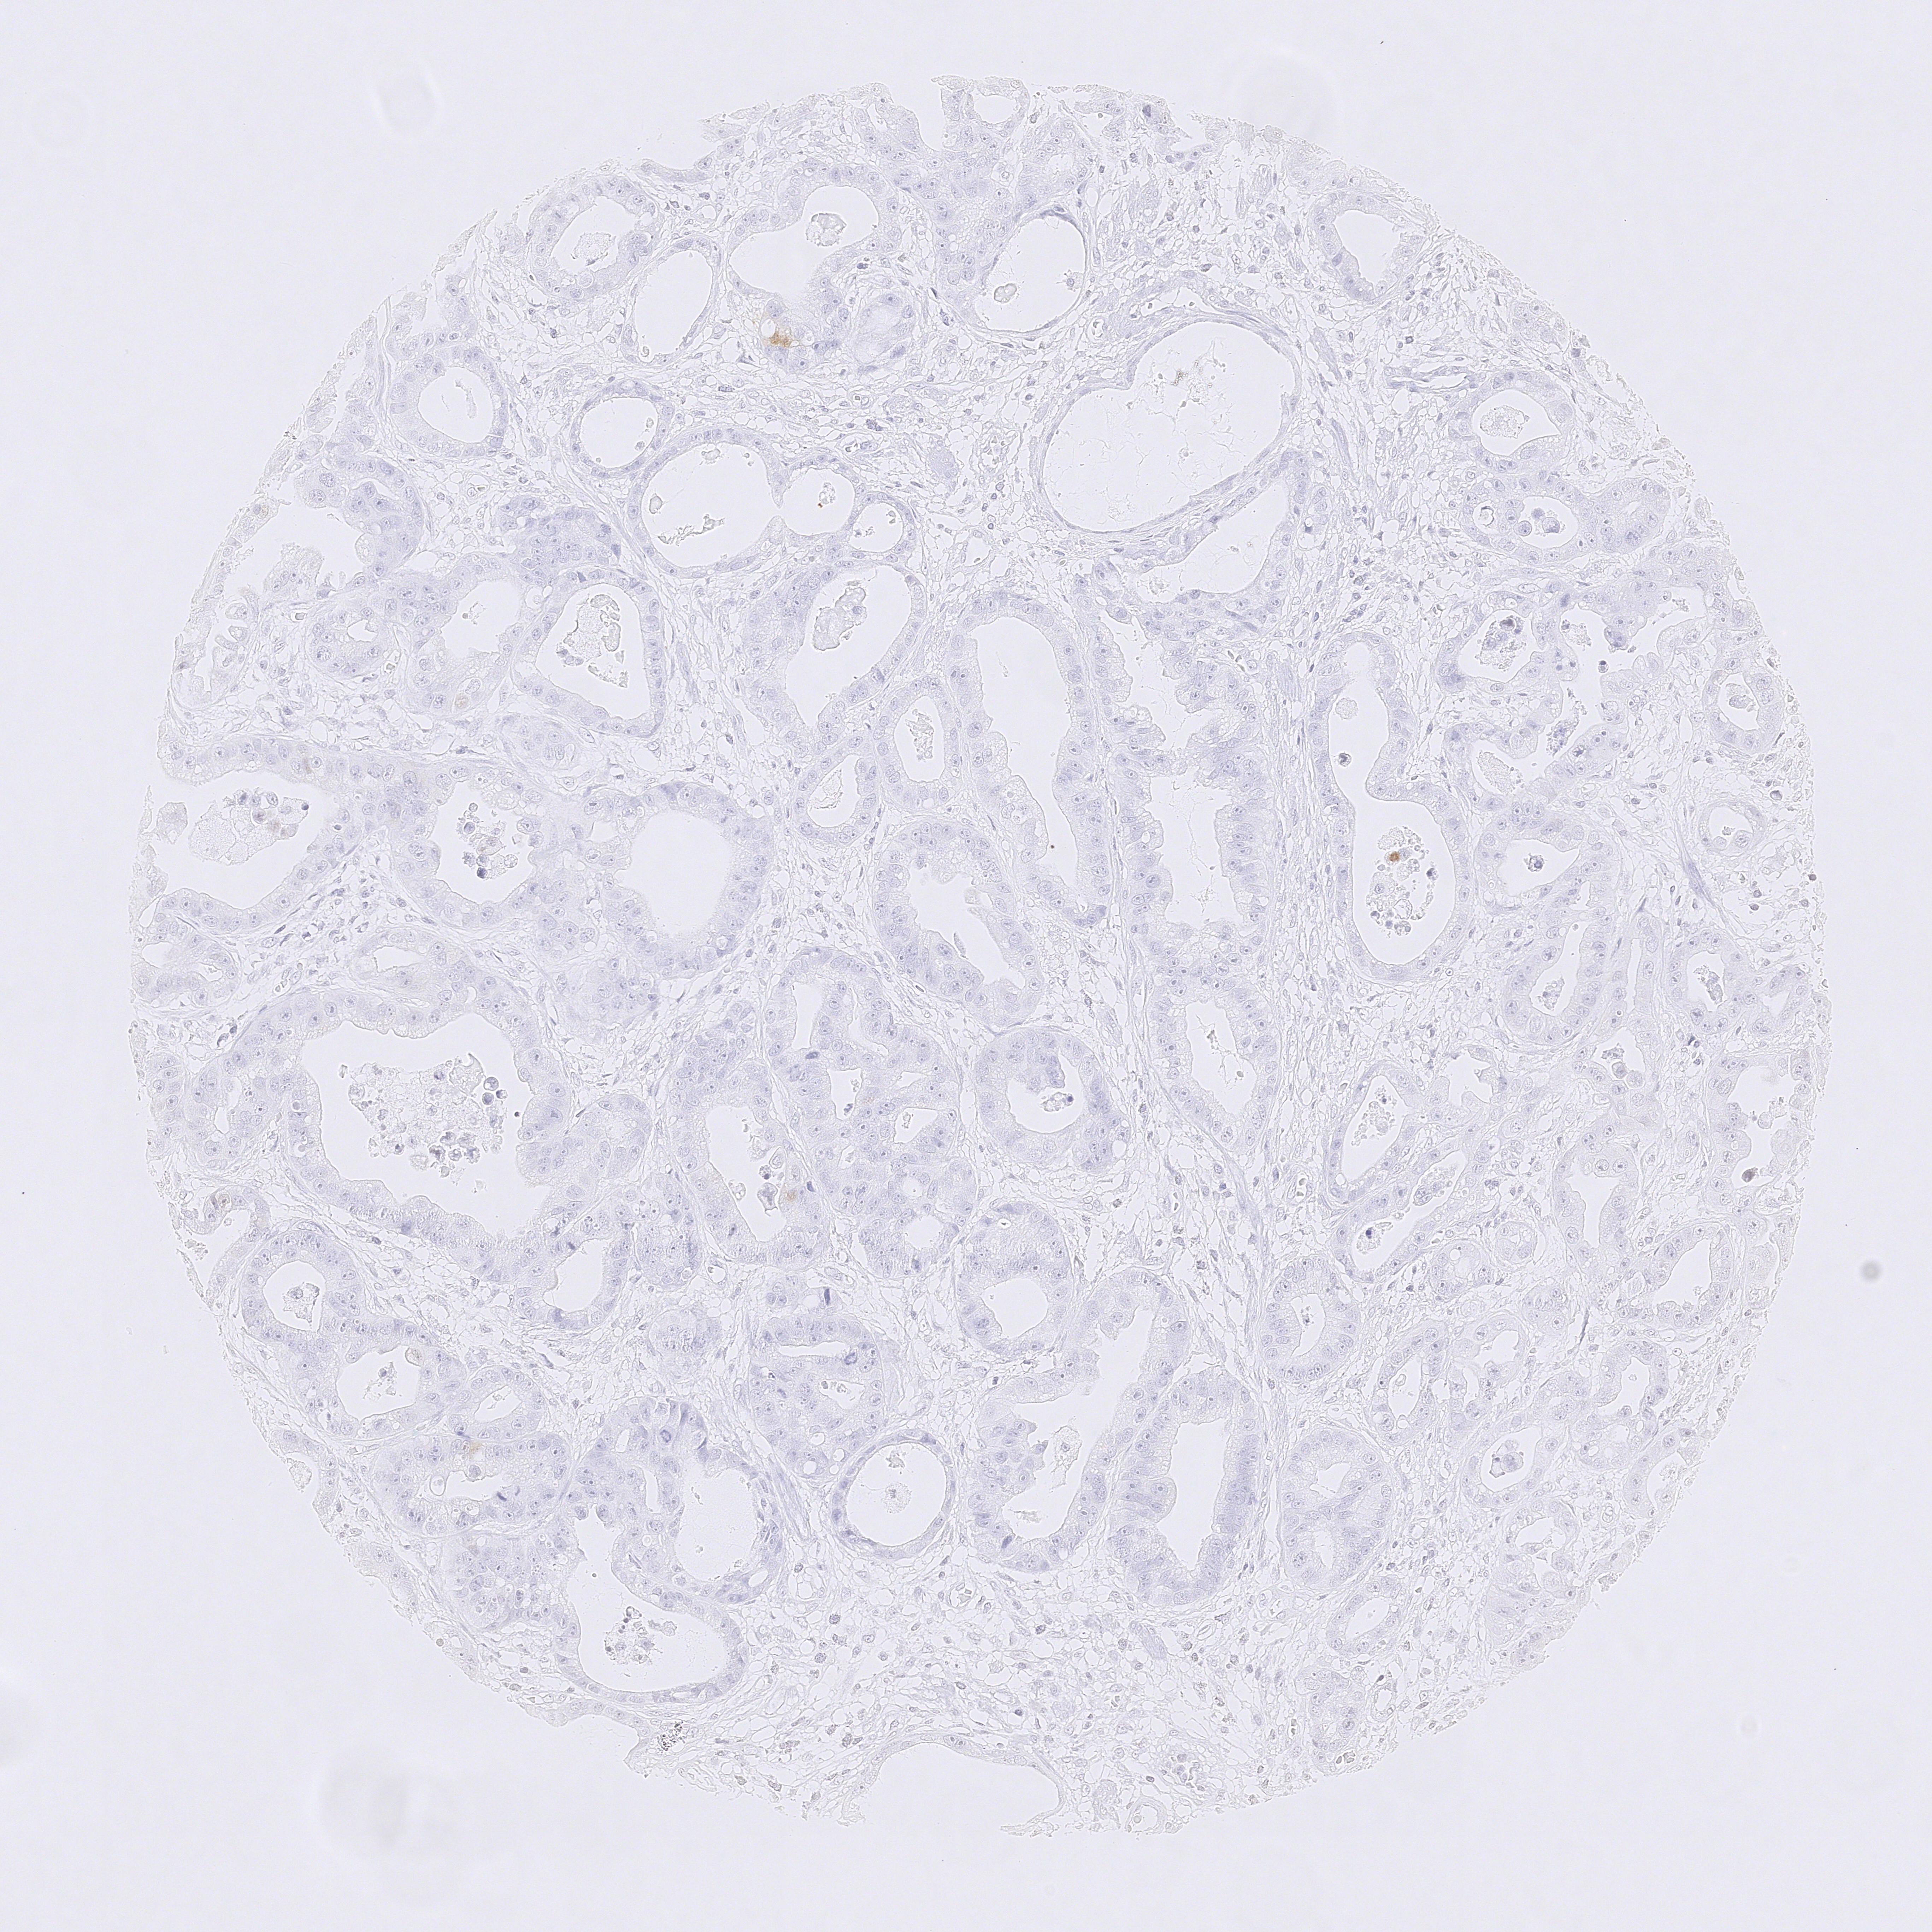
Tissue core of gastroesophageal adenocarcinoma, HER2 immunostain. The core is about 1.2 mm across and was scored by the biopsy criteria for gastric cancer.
IHC score: 0 (negative).